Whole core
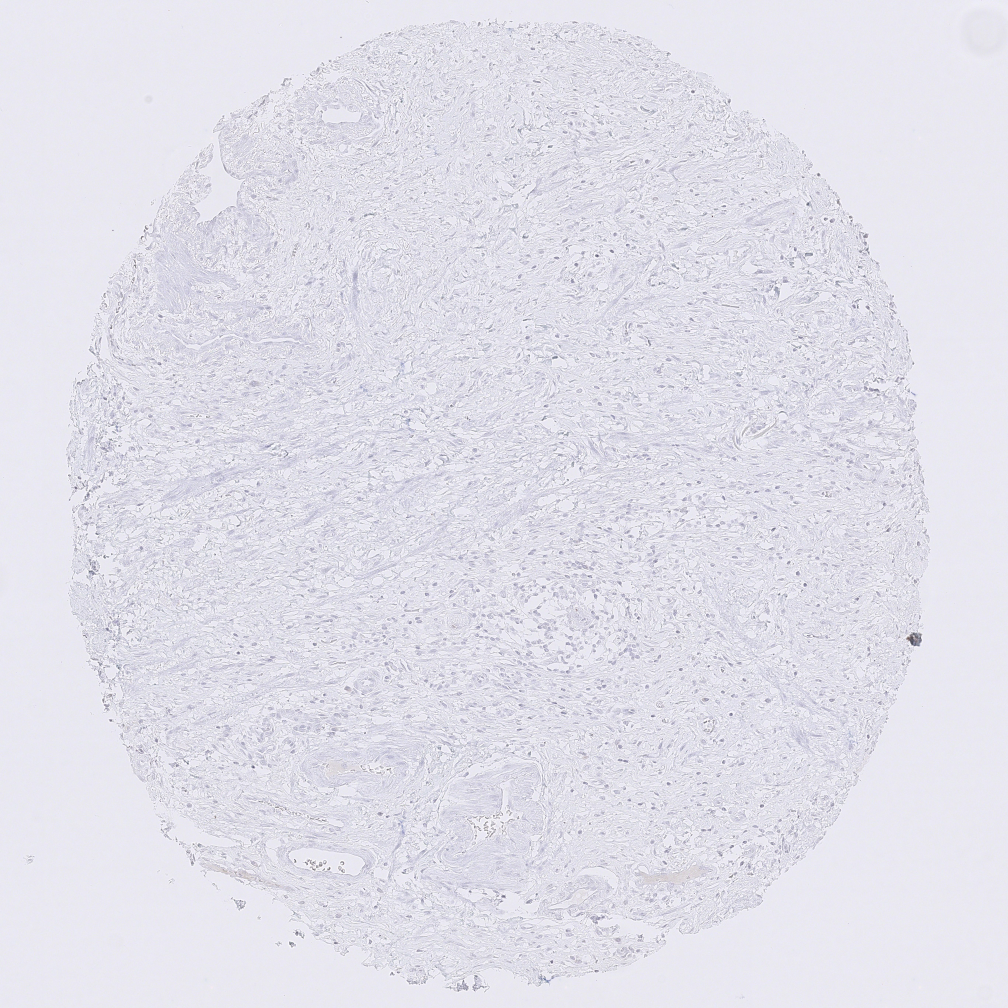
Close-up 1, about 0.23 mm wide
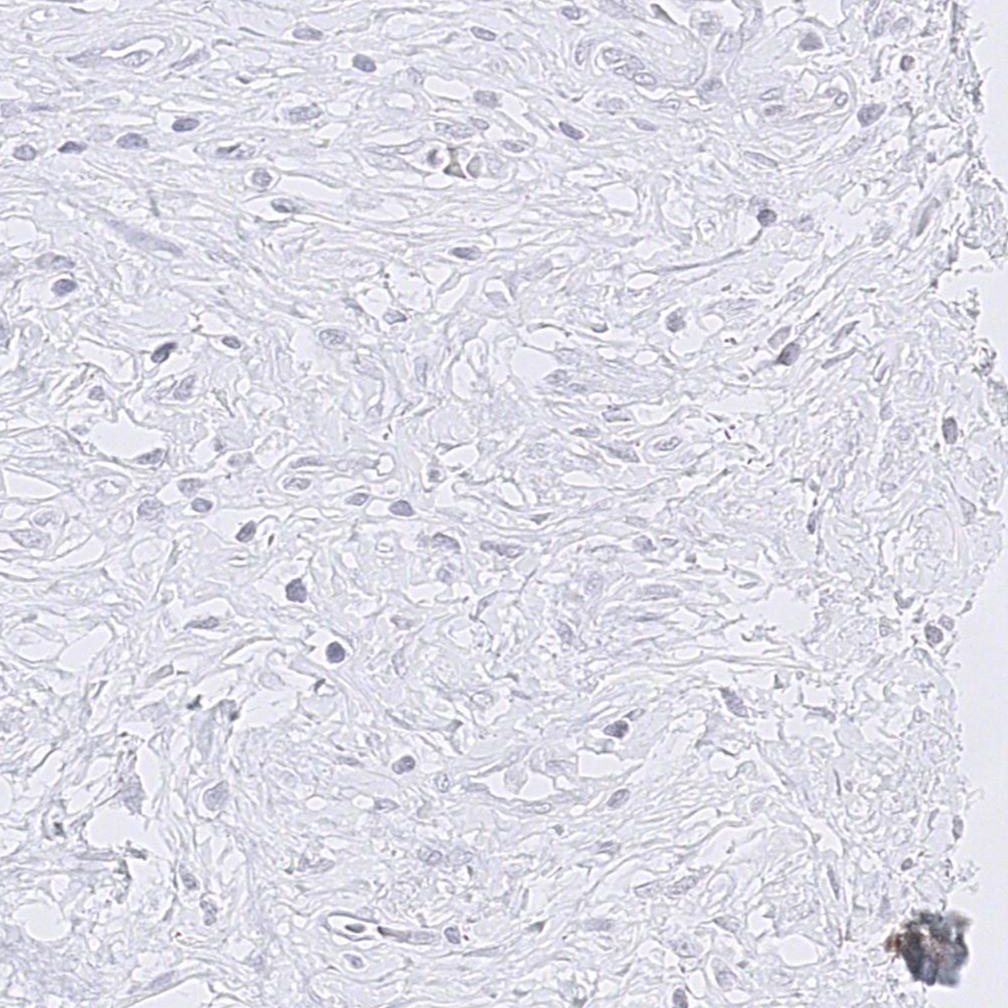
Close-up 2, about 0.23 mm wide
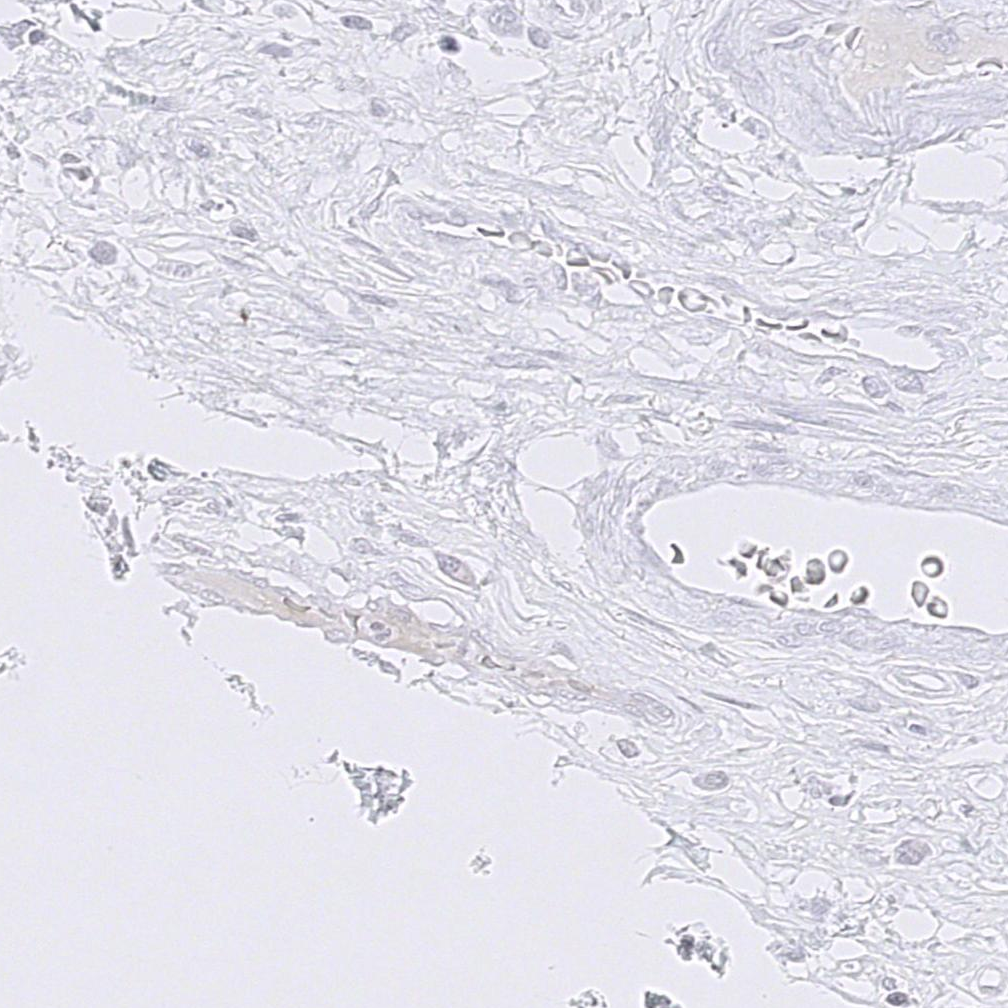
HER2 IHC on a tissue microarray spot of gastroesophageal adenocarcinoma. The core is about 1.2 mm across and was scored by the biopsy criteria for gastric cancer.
HER2 score: 0
Interpretation: negative